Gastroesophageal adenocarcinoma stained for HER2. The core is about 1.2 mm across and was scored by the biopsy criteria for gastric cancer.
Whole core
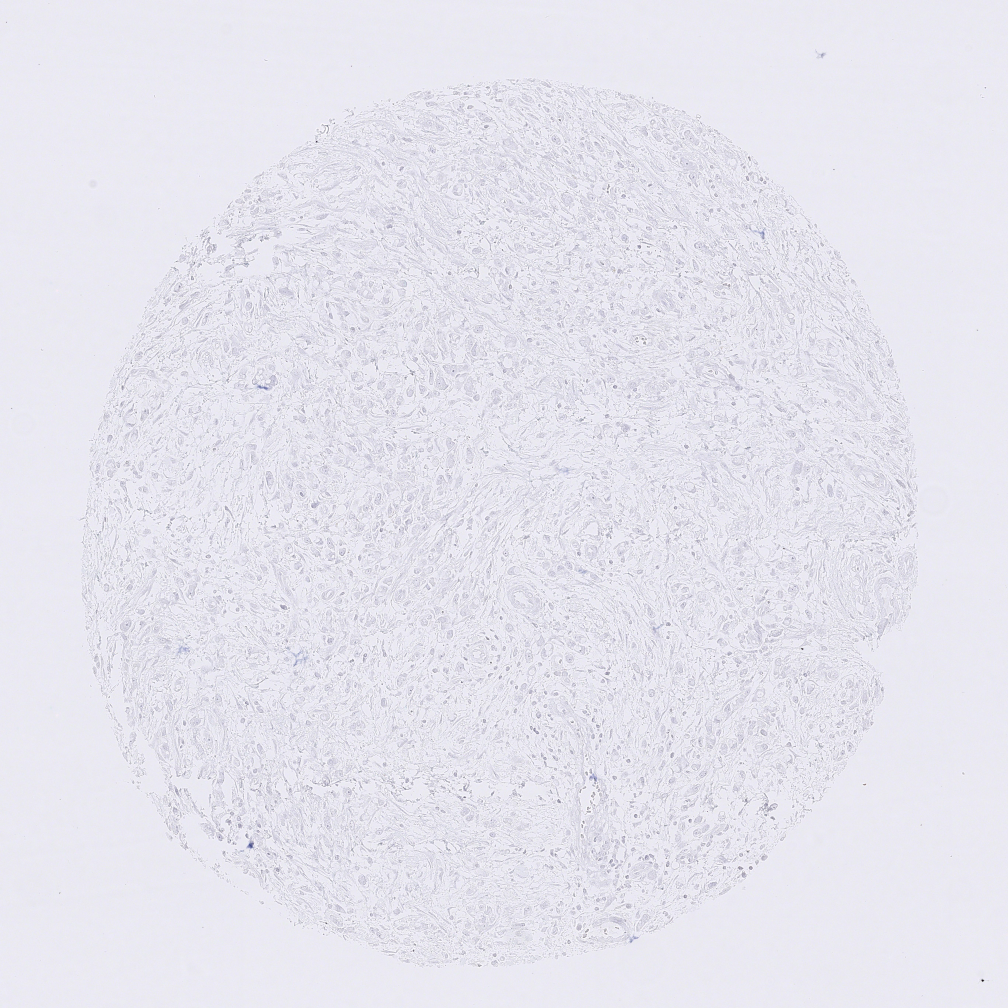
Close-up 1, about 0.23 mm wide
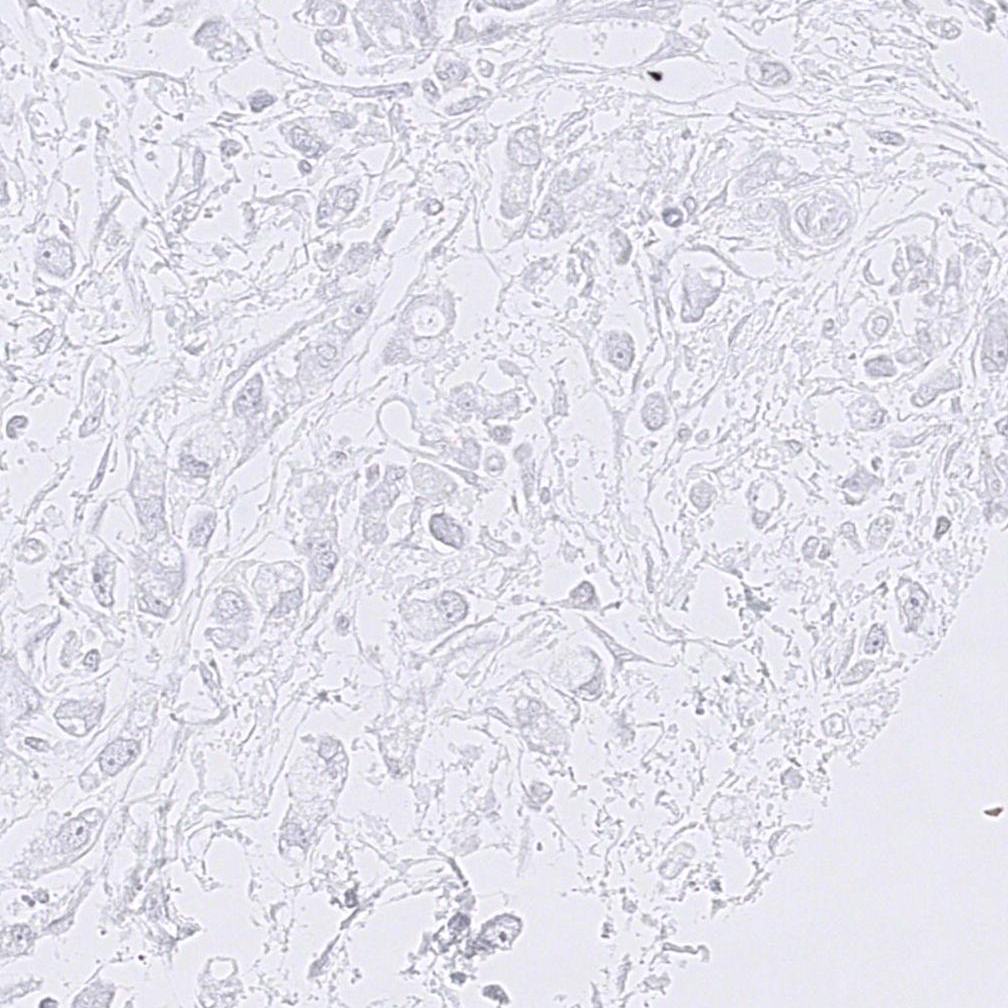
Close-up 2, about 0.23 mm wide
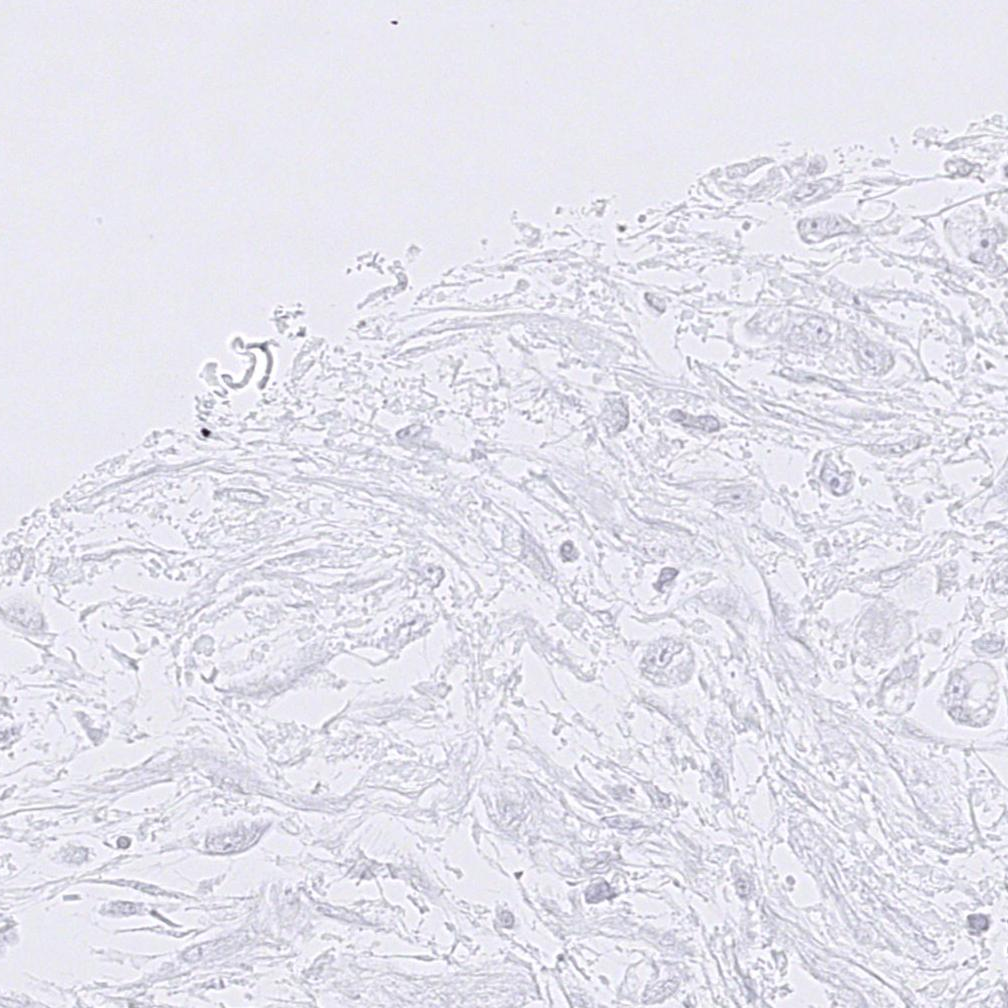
Score 0, which is negative.